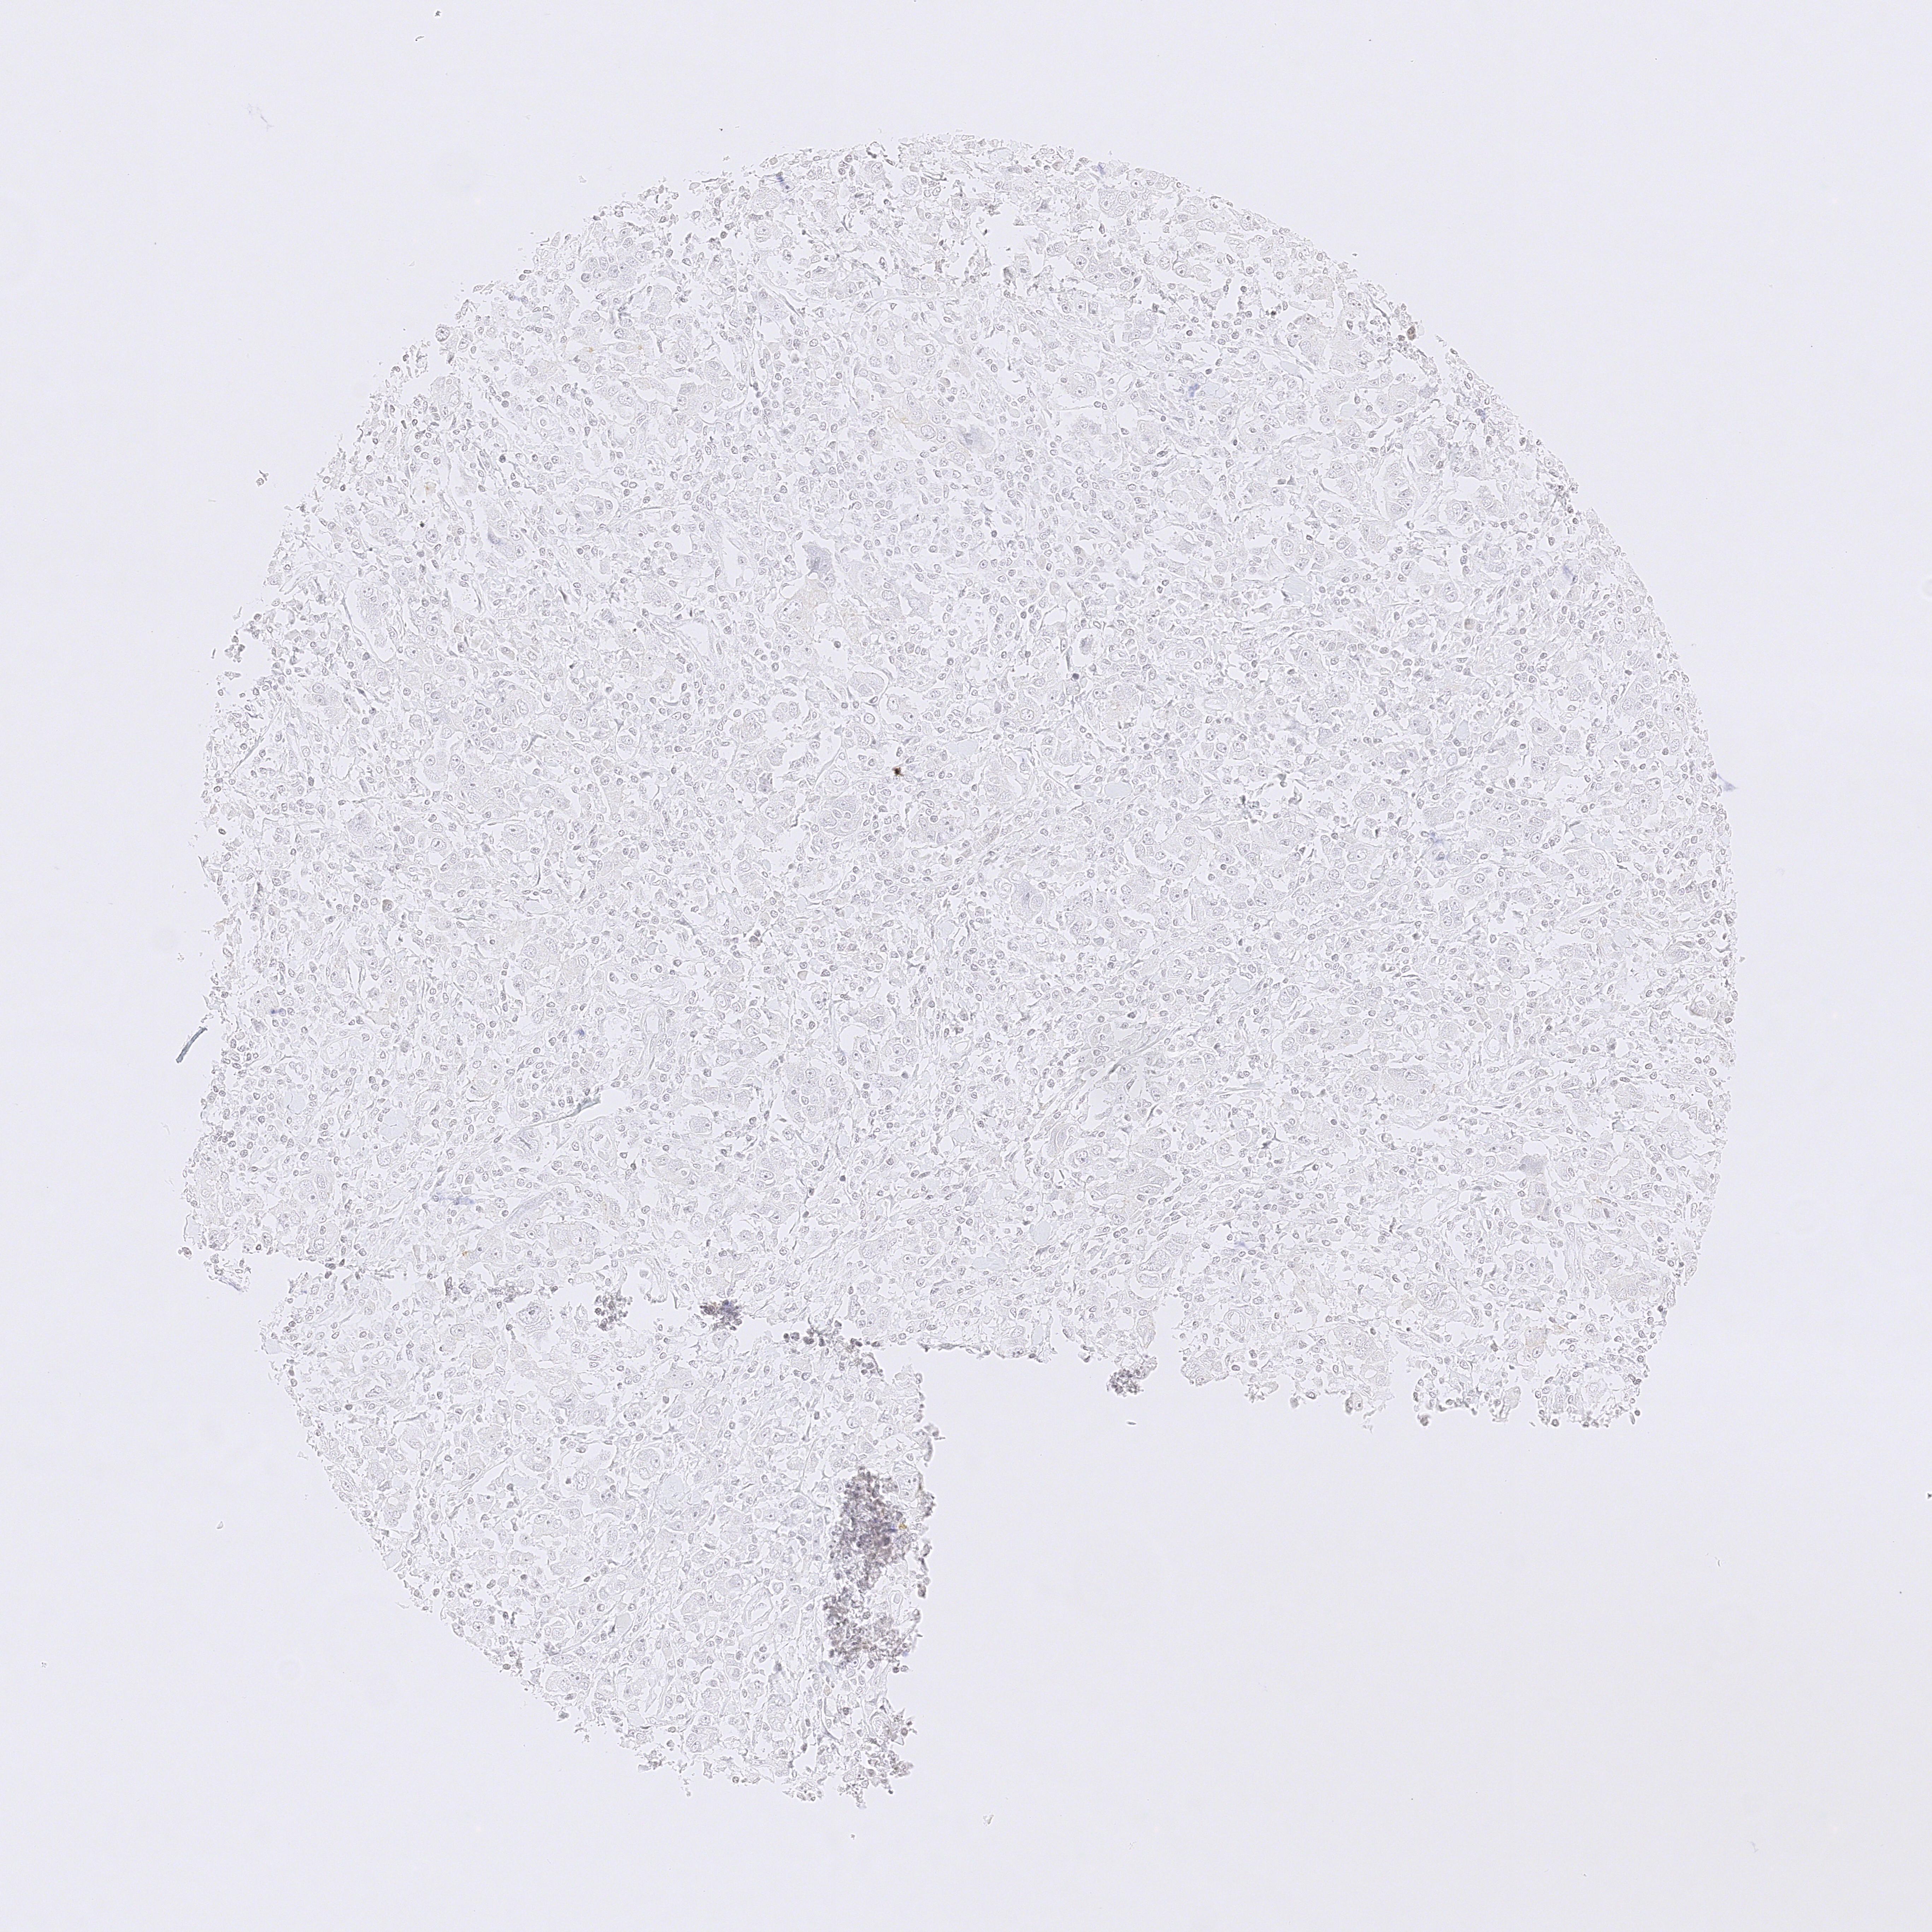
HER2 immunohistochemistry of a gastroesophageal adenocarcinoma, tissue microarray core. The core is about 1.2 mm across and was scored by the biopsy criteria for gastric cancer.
HER2 score: 0
Interpretation: negative